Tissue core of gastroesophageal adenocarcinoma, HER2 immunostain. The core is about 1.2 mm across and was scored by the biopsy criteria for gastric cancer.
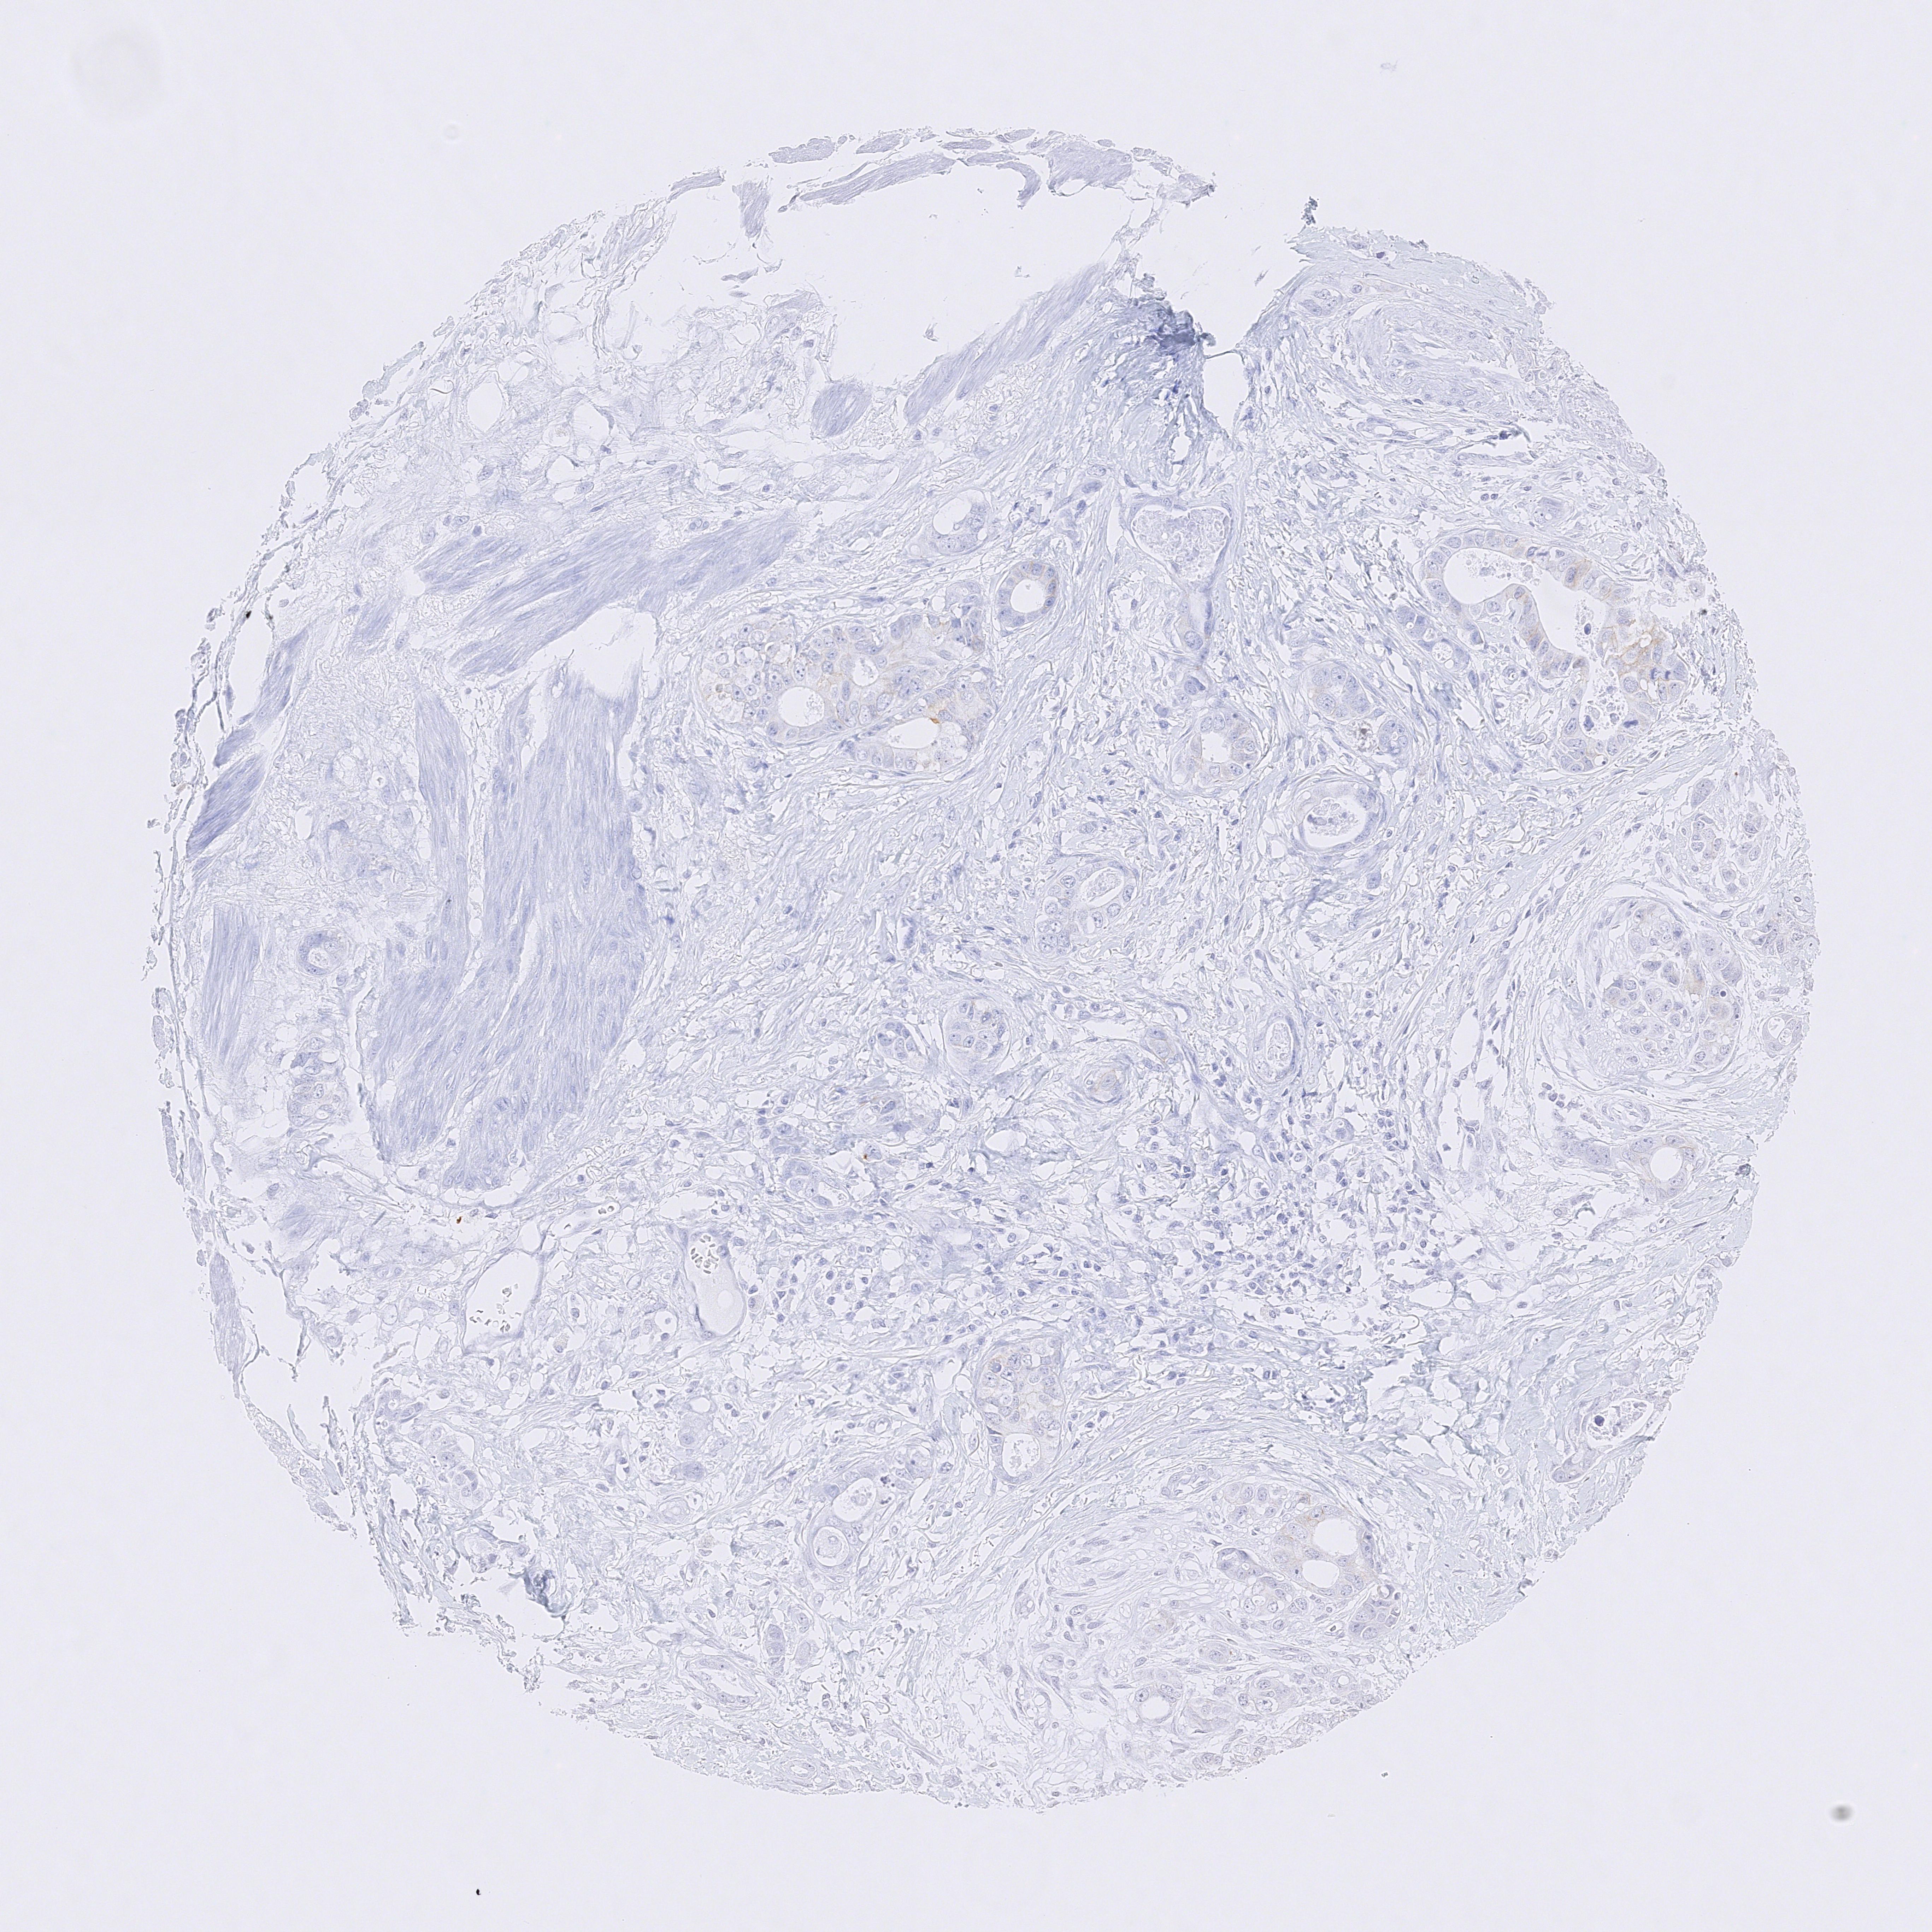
Negative for HER2 by immunohistochemistry (score 0).